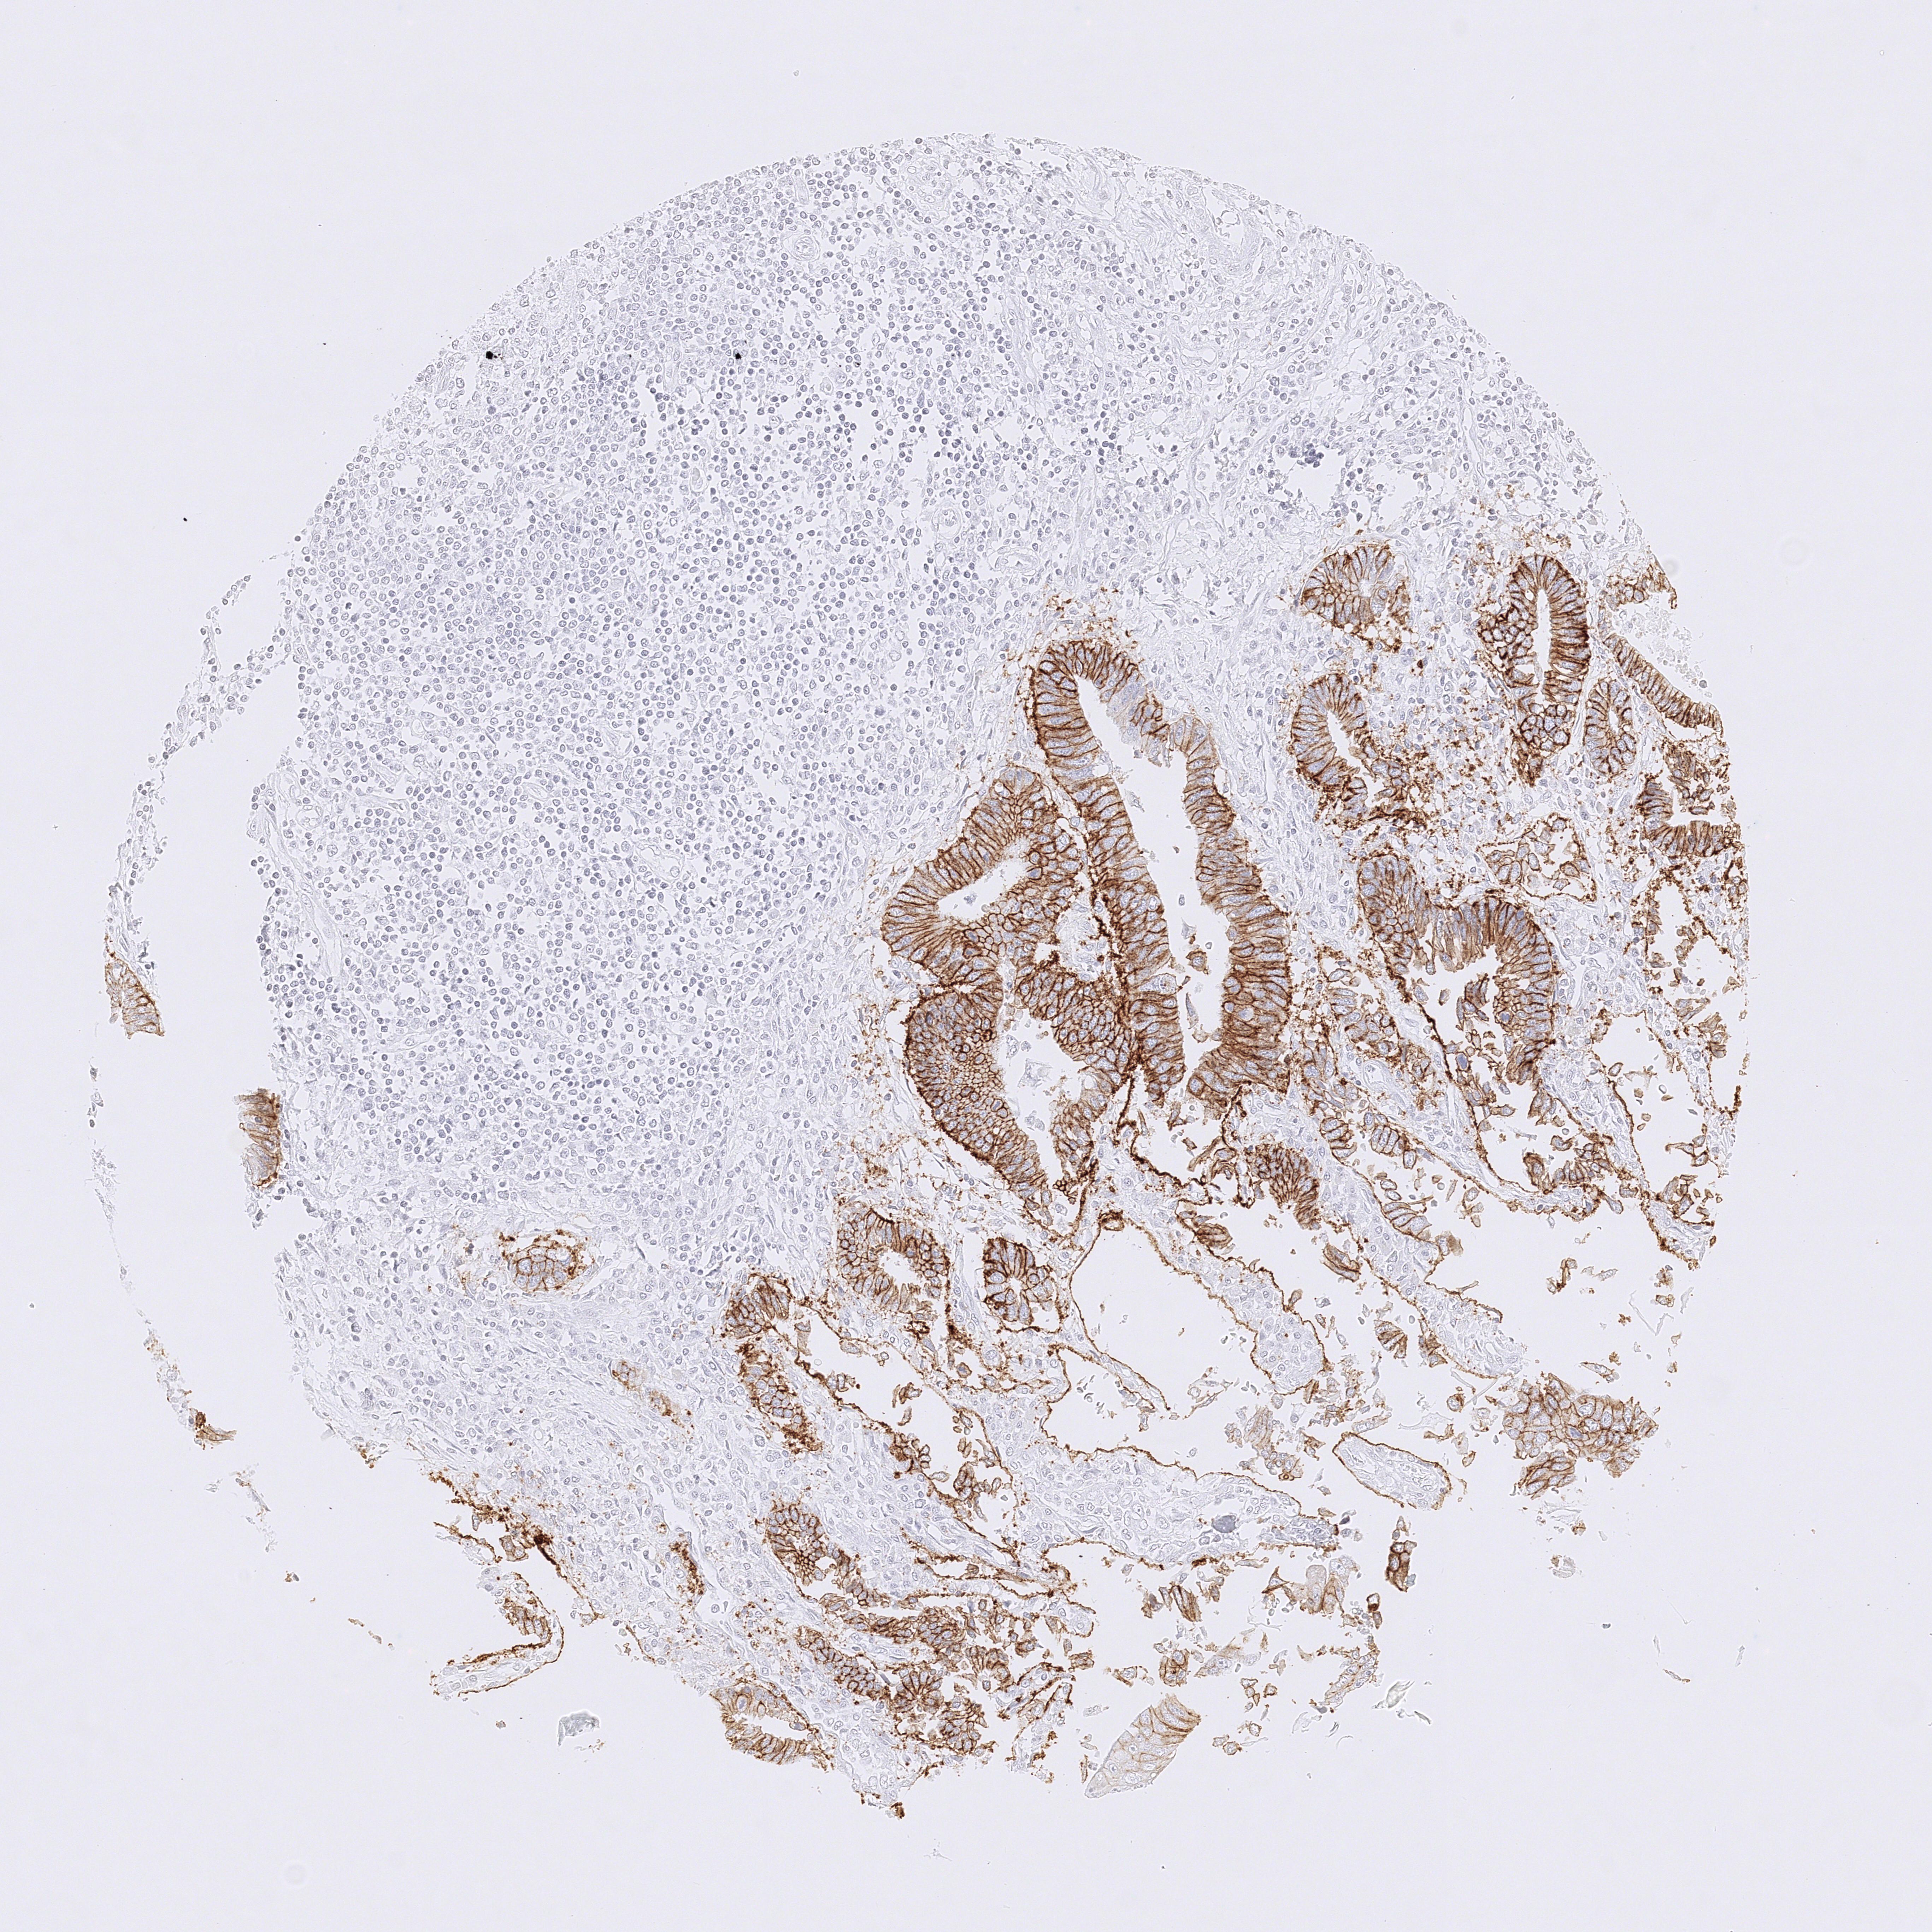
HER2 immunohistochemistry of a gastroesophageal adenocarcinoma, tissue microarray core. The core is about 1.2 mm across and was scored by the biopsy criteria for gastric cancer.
Positive for HER2 by immunohistochemistry (score 3+).